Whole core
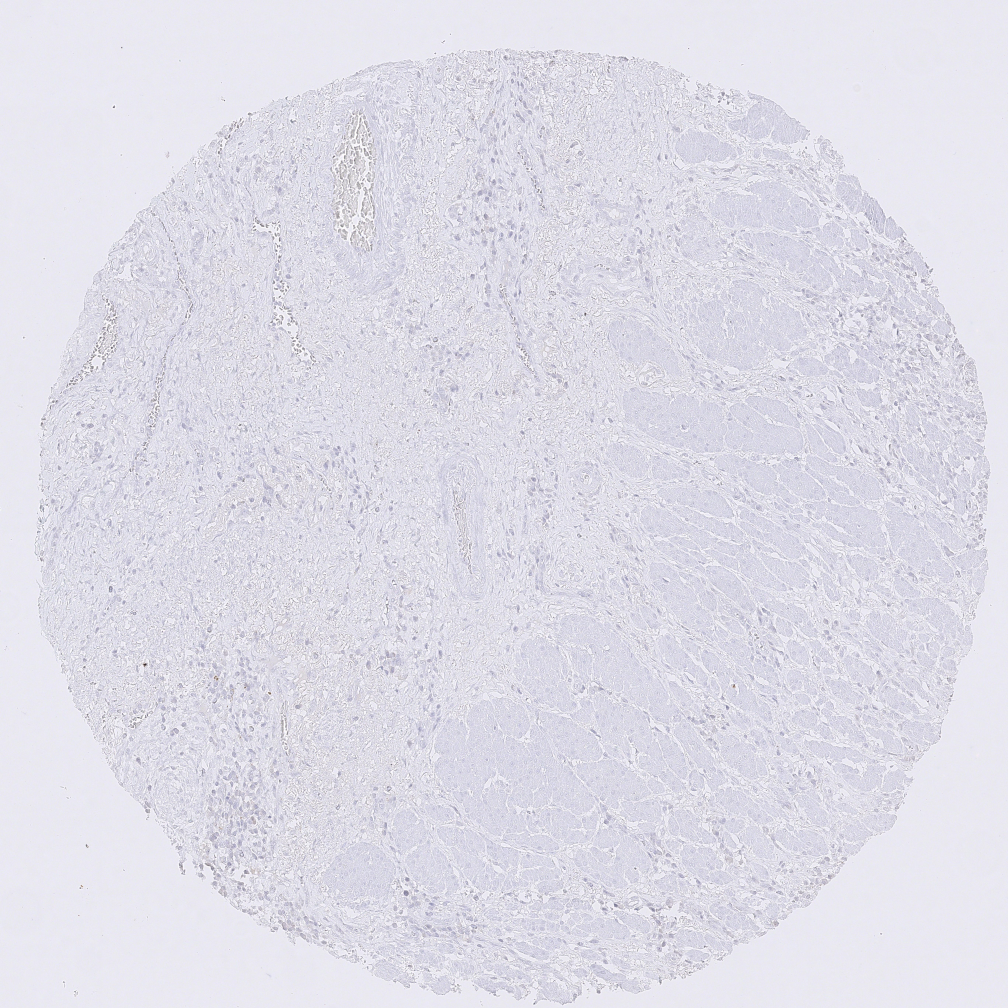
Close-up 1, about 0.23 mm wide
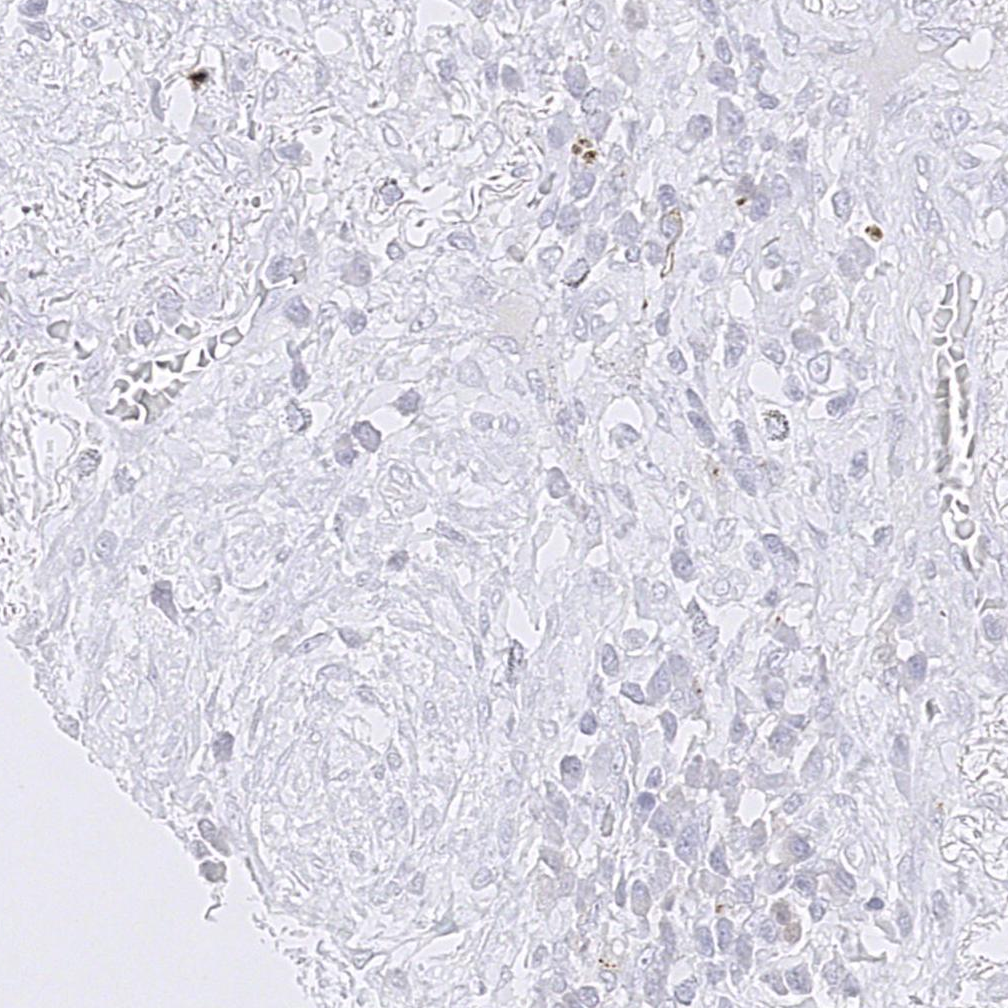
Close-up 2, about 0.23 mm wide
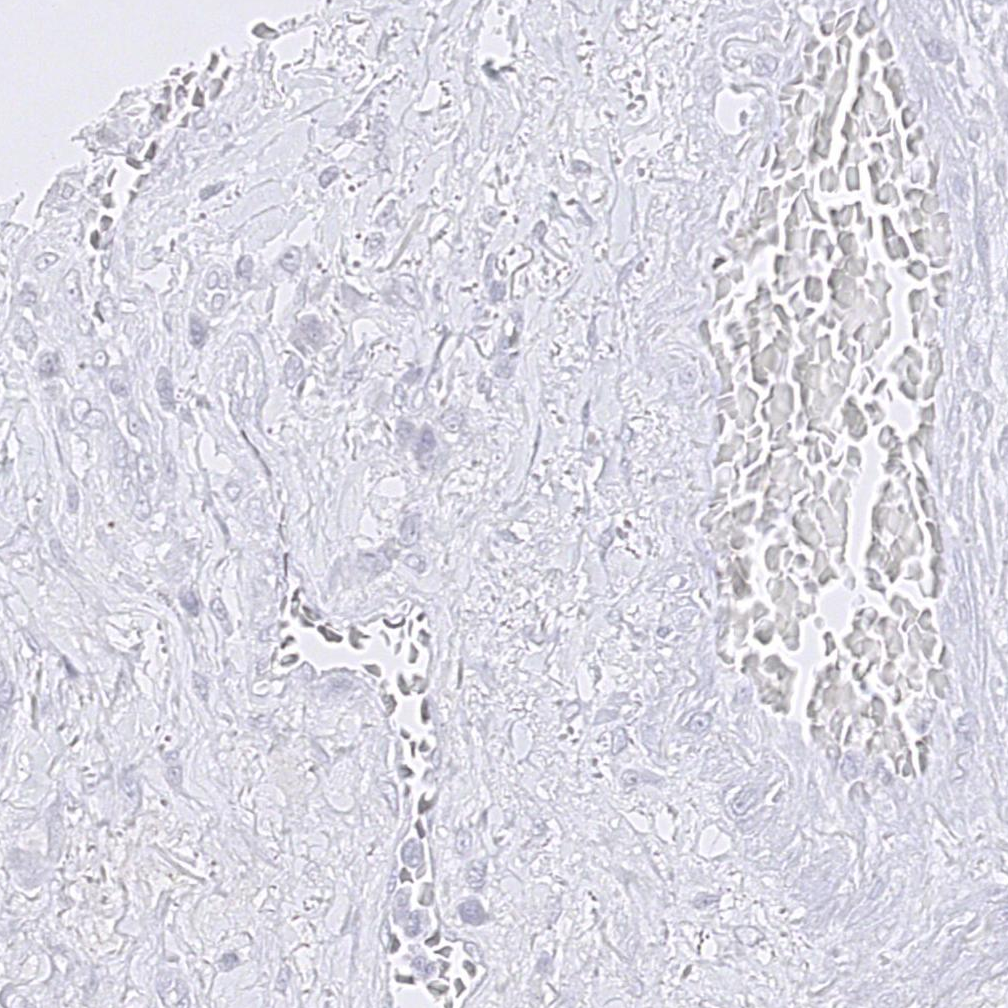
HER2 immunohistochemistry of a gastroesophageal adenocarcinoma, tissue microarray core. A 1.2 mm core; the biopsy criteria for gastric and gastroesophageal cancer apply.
HER2 score: 0
Interpretation: negative